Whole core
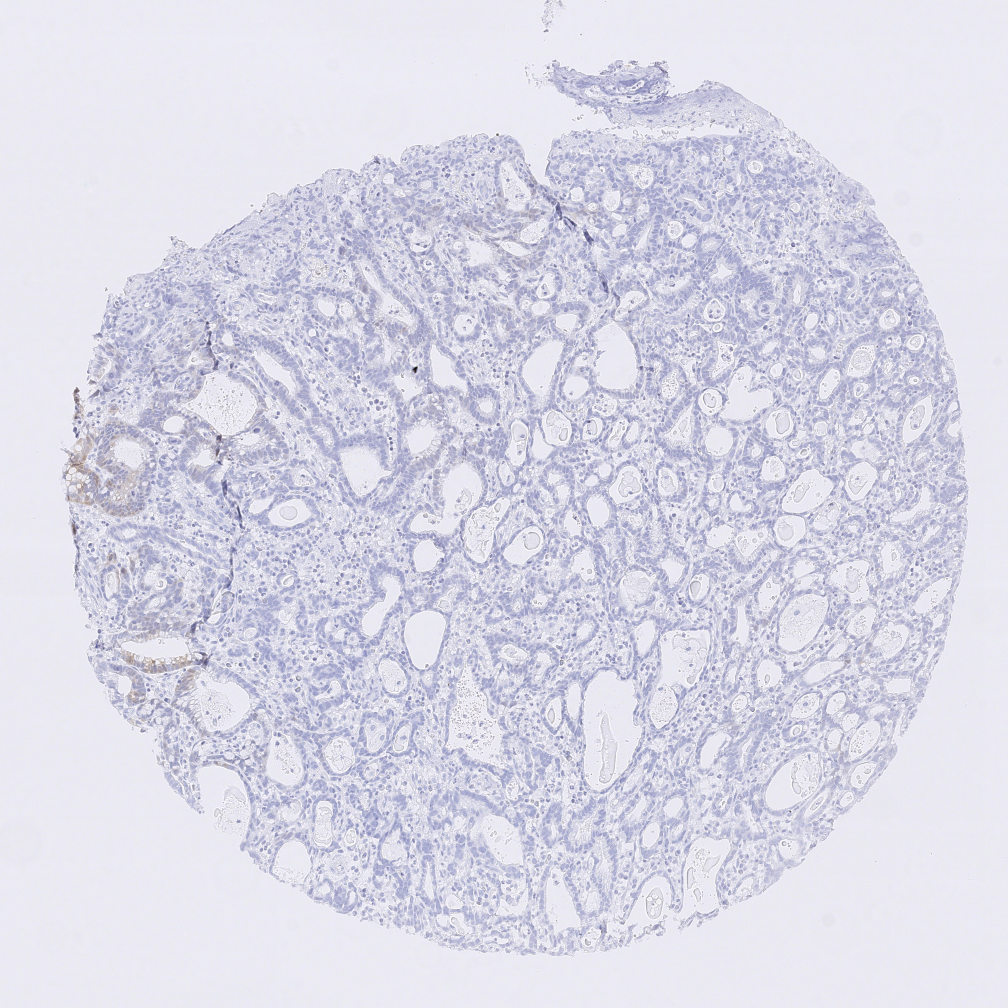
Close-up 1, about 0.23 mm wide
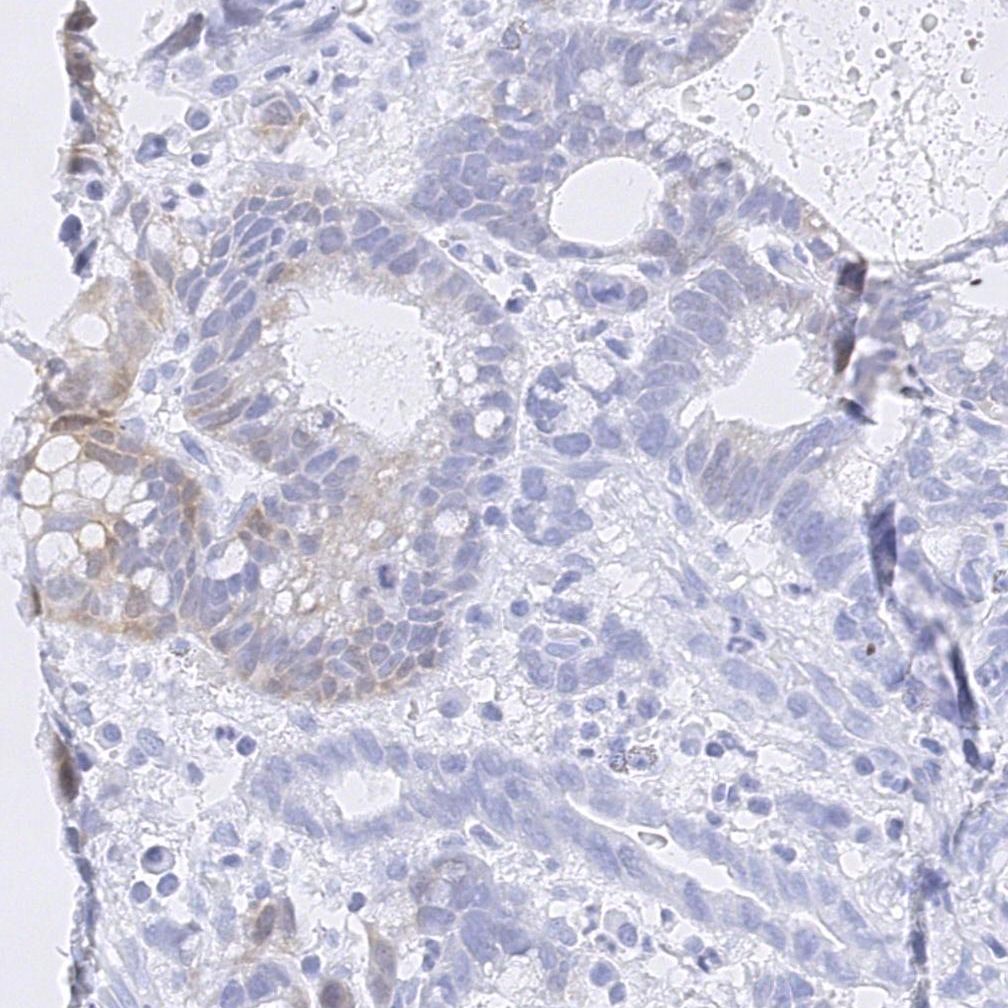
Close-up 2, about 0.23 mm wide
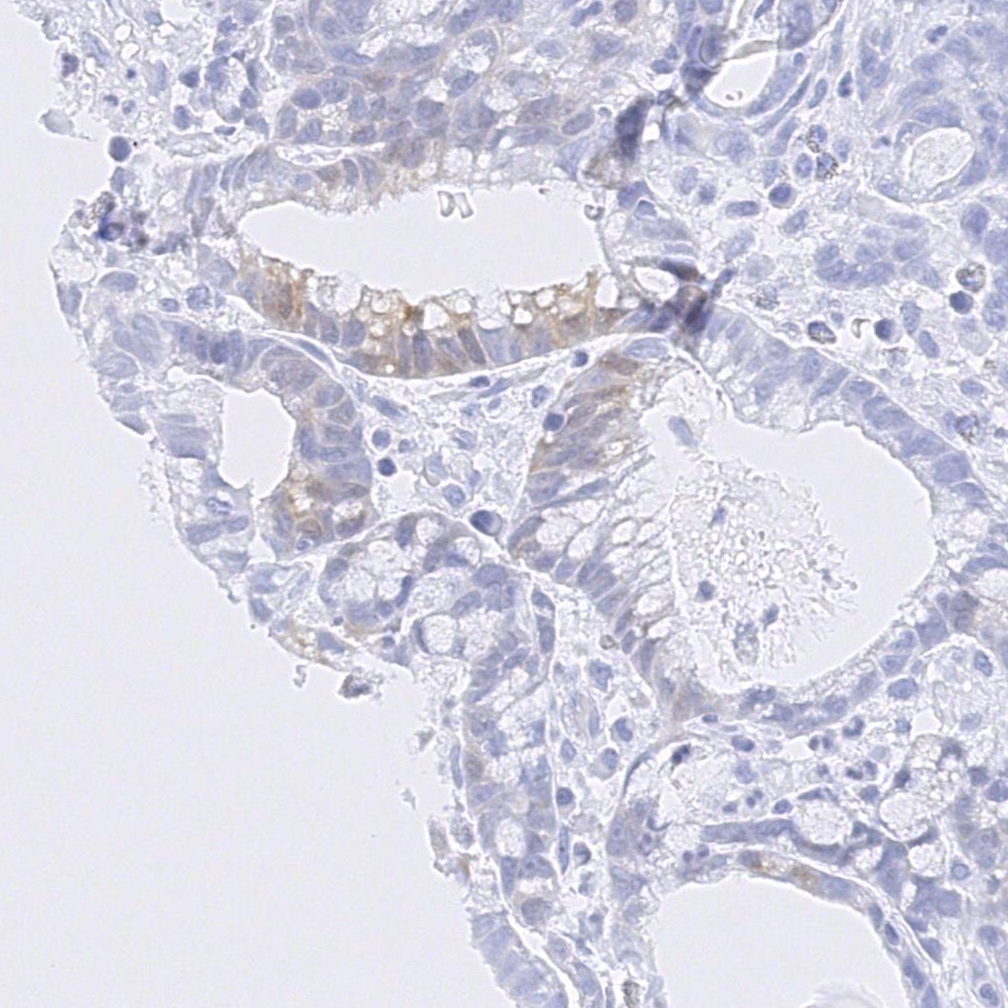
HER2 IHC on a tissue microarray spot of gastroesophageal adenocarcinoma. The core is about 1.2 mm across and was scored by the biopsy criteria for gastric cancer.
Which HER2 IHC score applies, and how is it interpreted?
Score 0, which is negative.